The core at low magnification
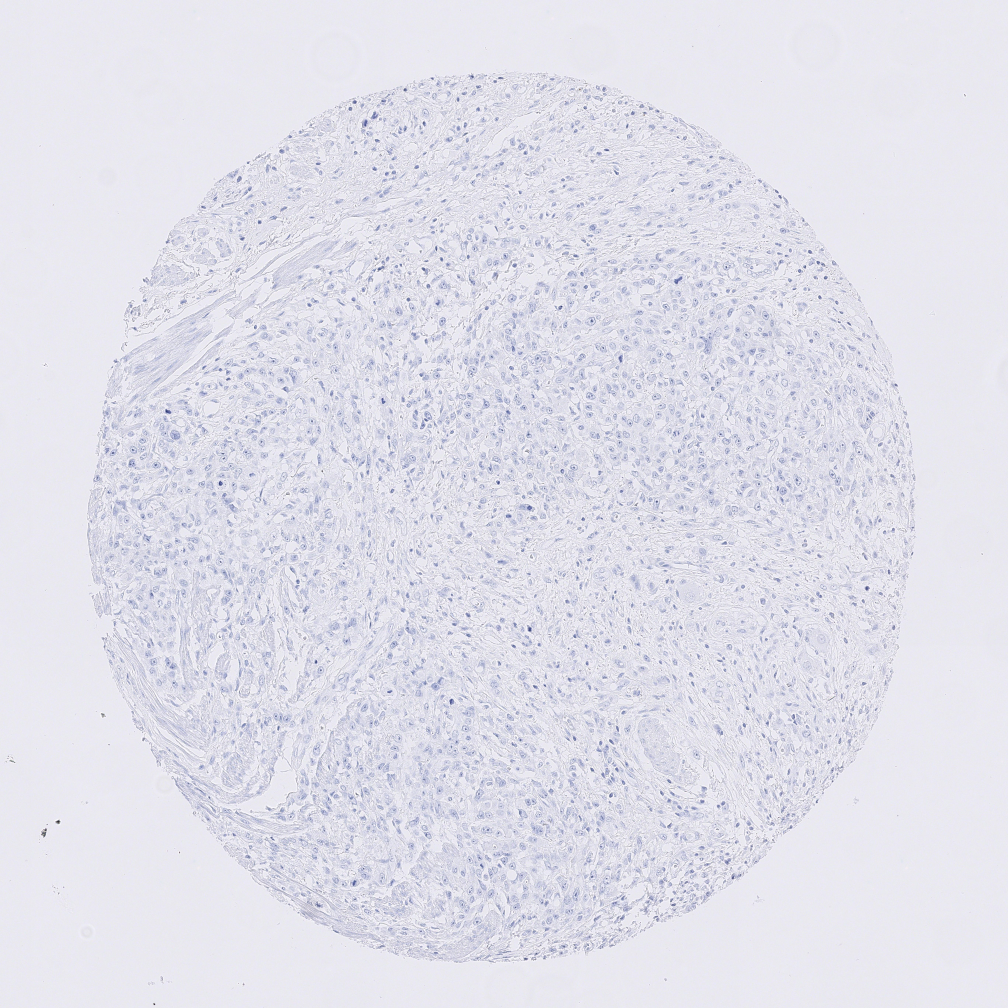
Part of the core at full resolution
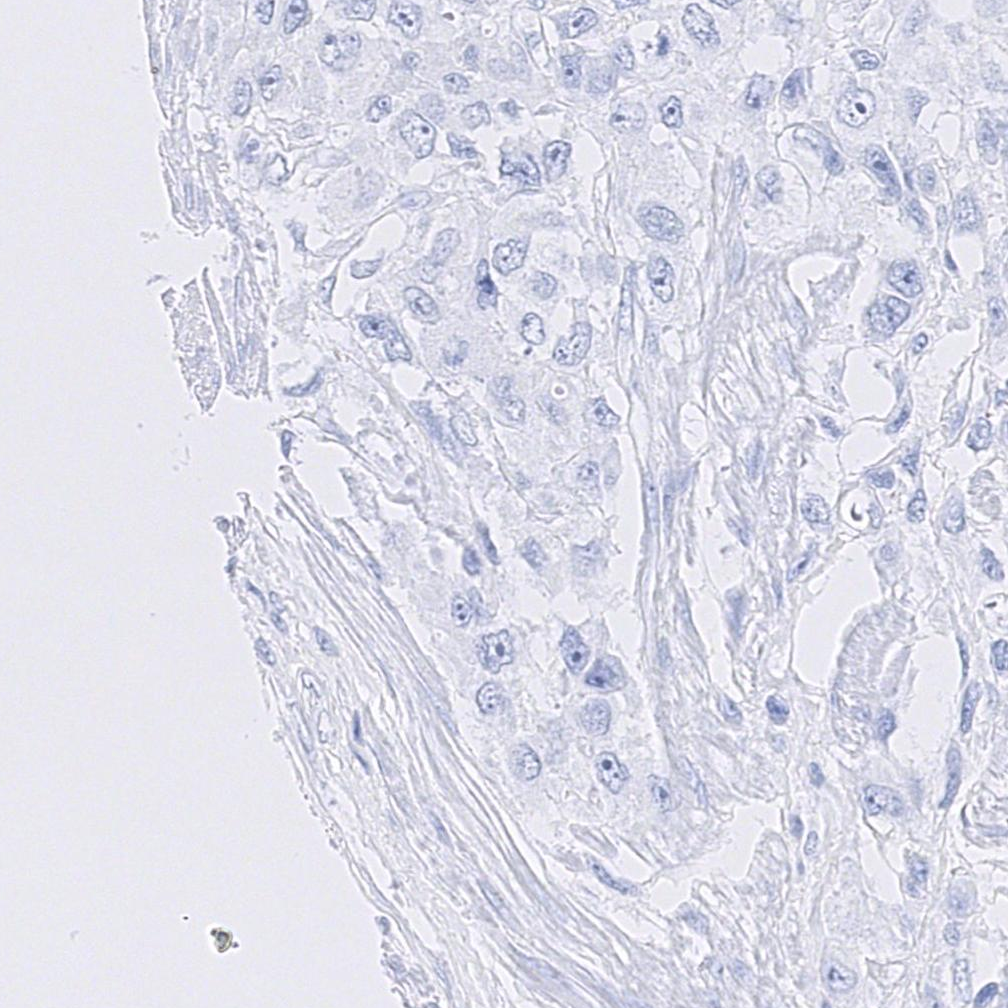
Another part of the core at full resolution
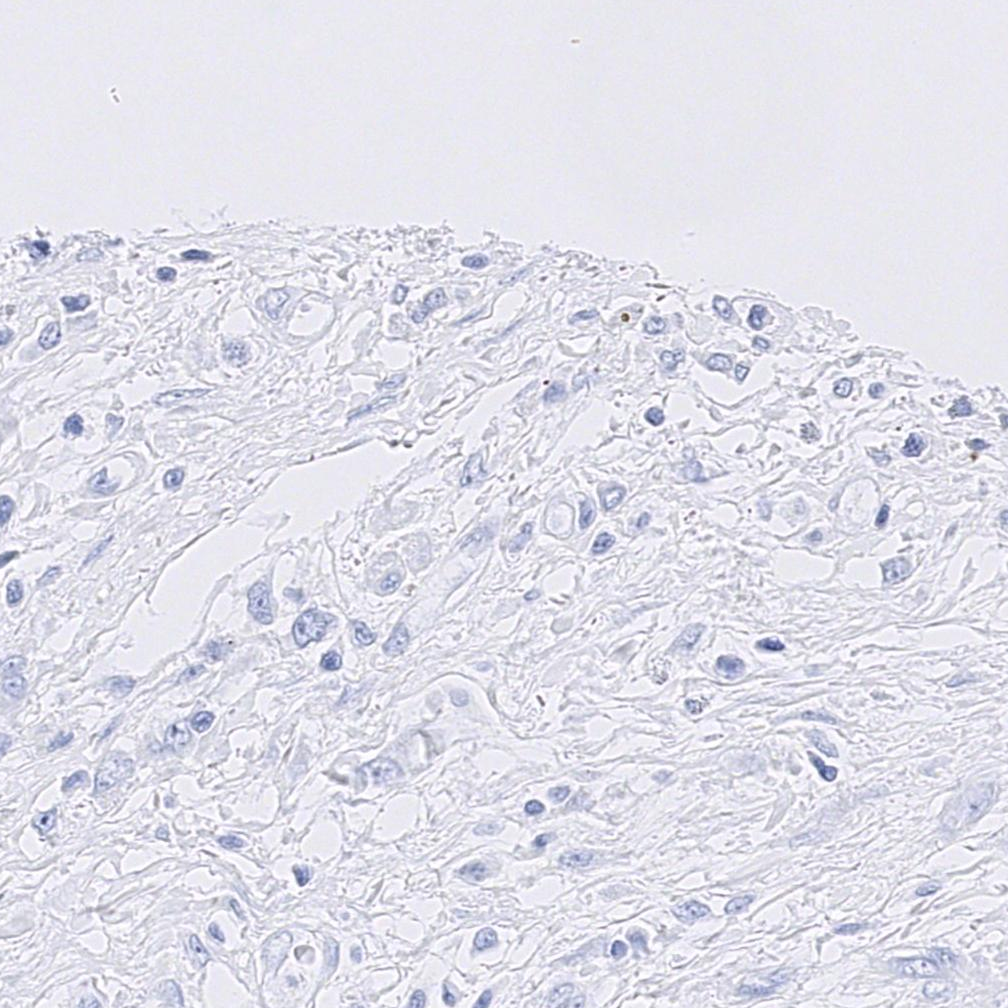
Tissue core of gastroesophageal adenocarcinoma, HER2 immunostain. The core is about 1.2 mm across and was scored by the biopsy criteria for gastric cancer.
HER2 score: 0, negative. This score means no membrane staining, or staining in fewer than 5 tumor cells.